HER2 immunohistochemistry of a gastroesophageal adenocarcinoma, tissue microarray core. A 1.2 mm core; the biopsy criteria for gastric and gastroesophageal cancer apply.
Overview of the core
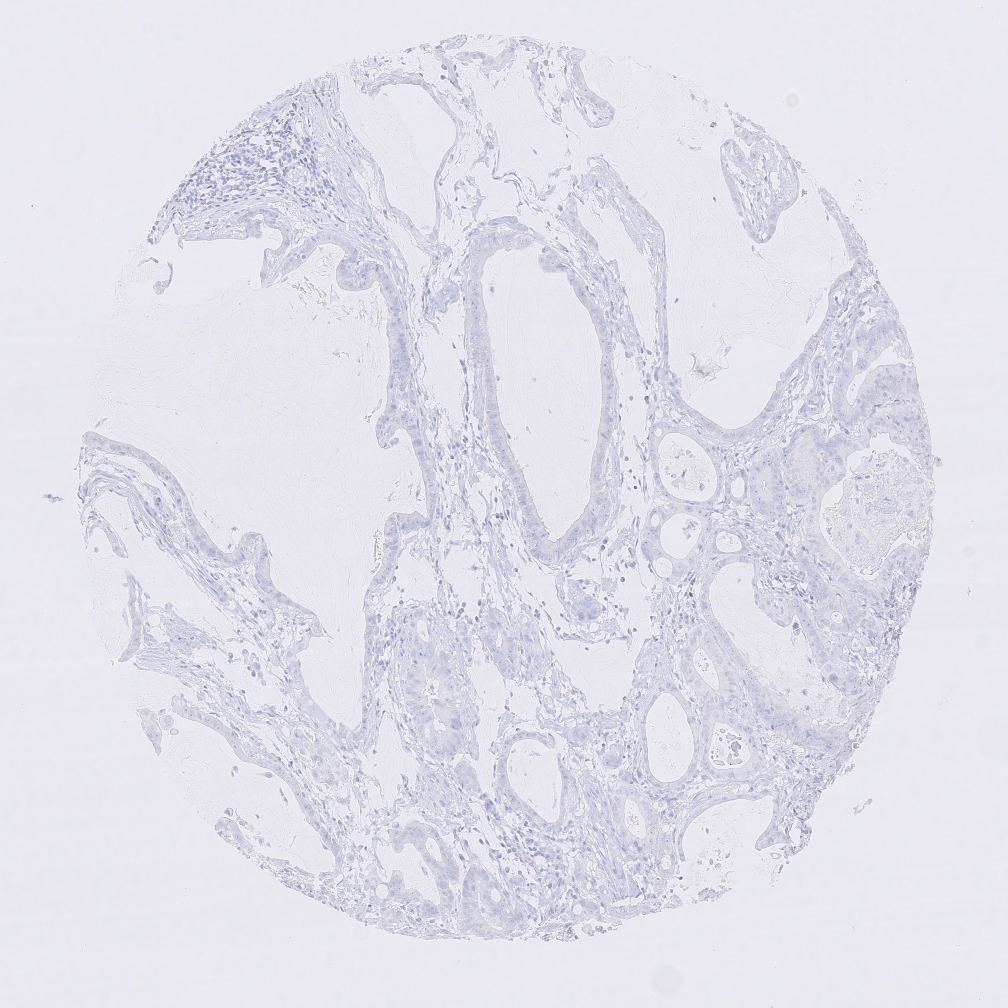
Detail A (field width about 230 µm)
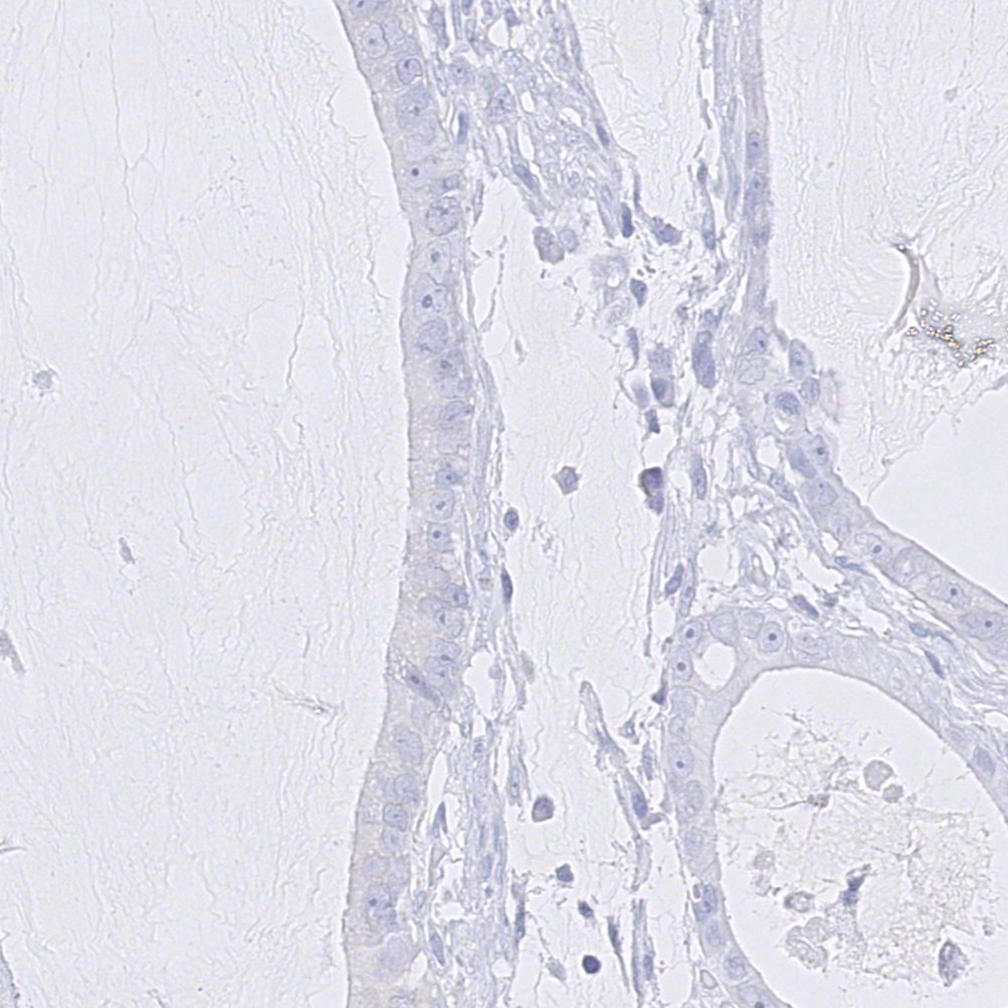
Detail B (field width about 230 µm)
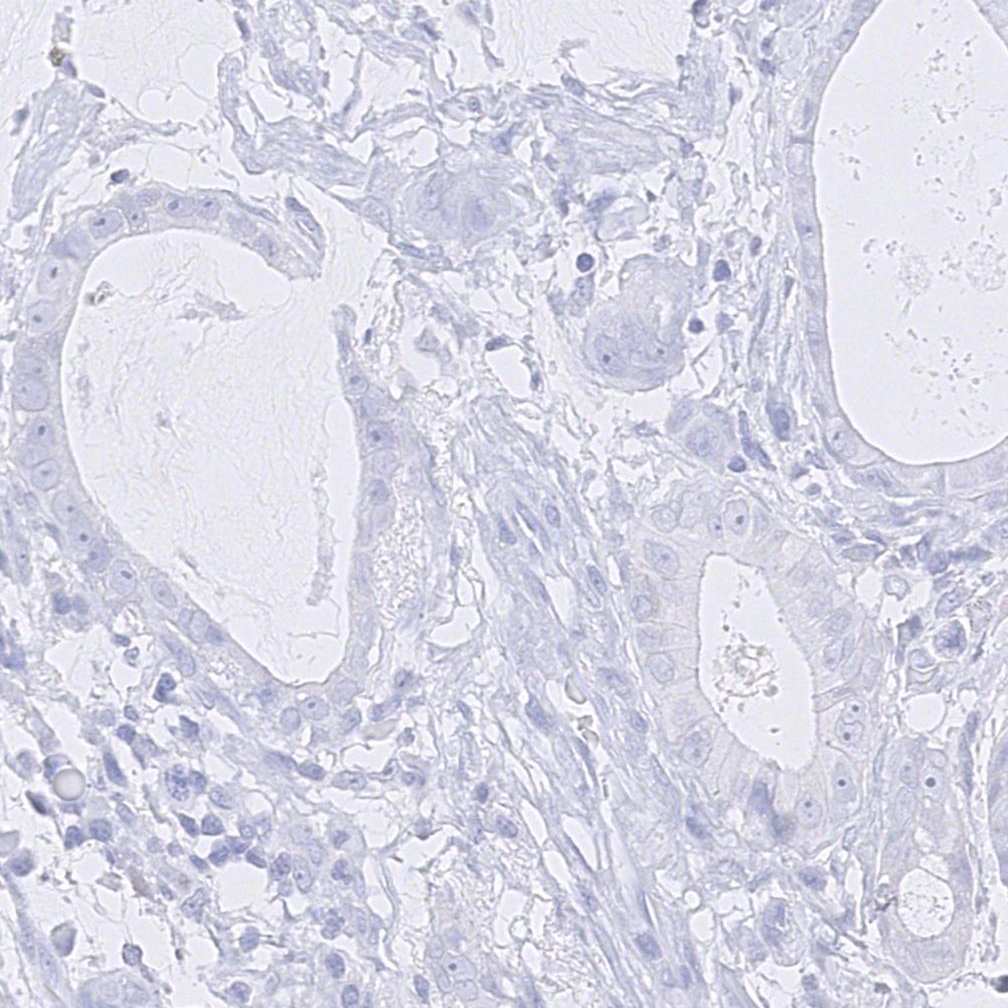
HER2 score: 0
Interpretation: negative